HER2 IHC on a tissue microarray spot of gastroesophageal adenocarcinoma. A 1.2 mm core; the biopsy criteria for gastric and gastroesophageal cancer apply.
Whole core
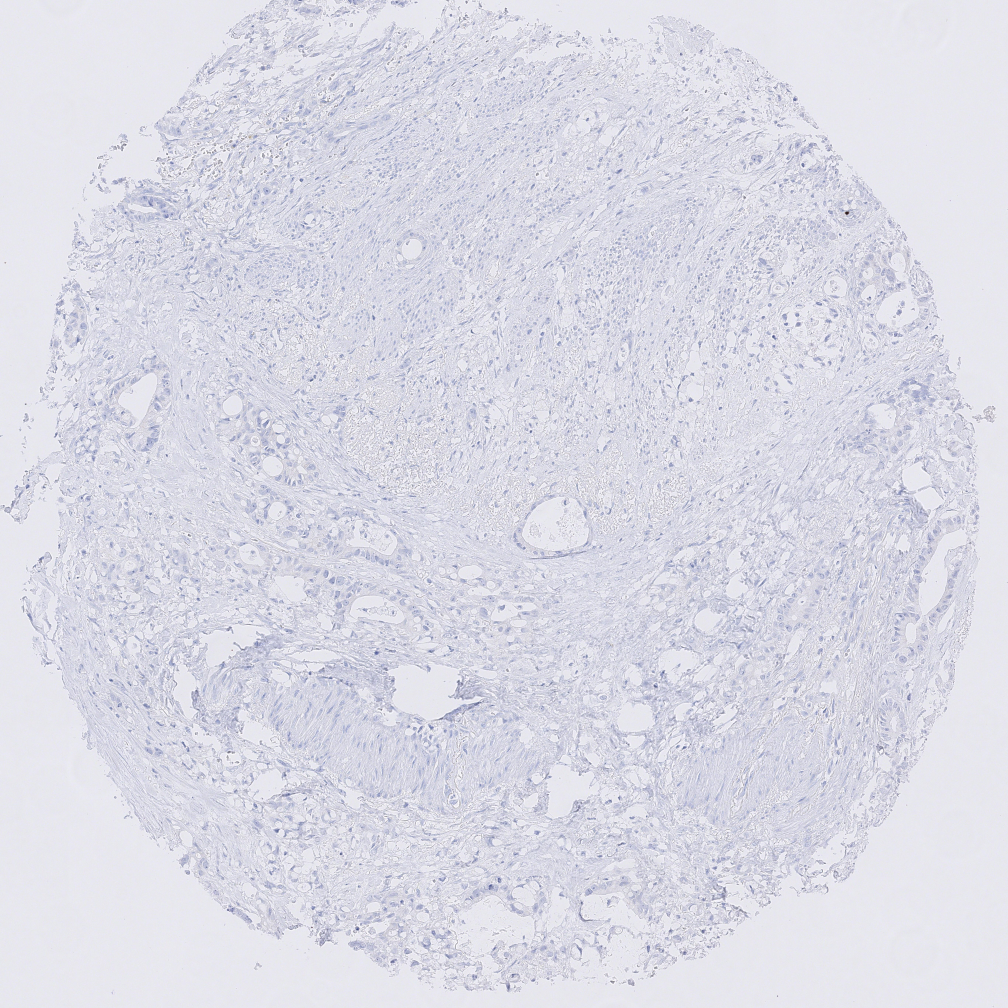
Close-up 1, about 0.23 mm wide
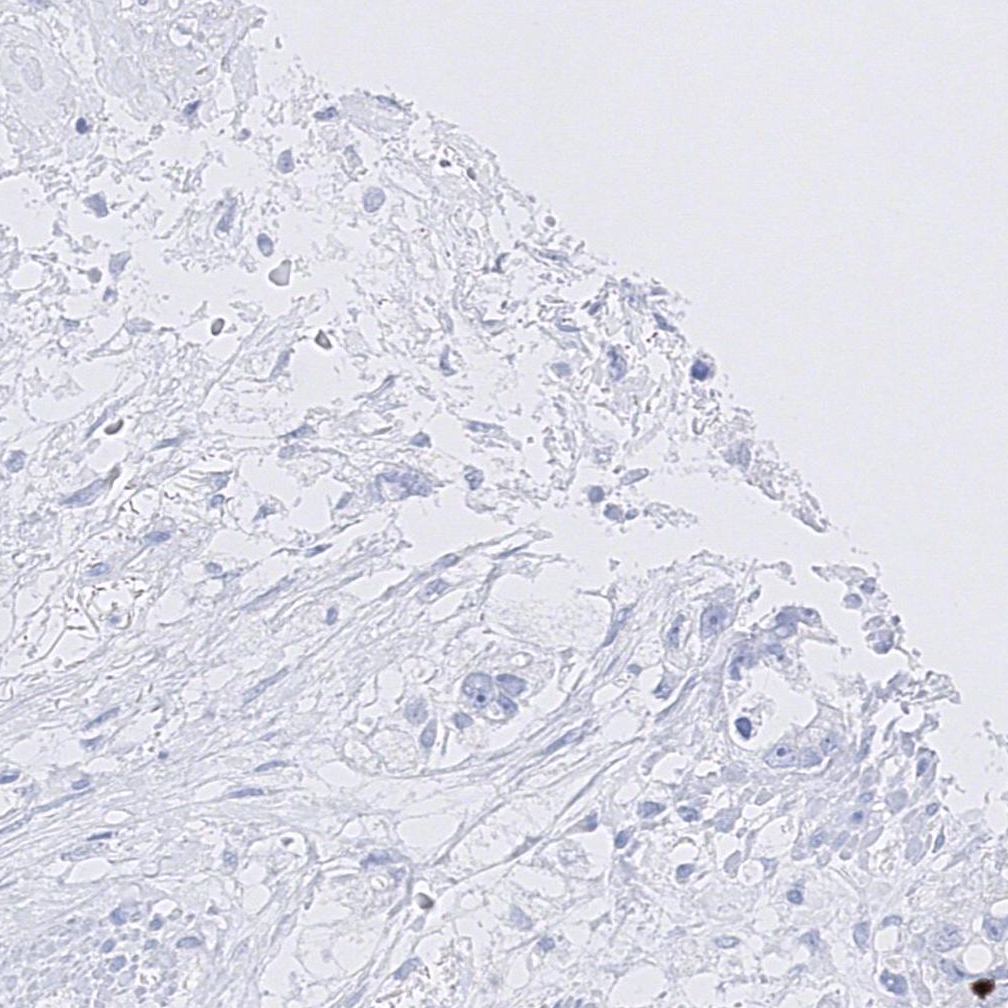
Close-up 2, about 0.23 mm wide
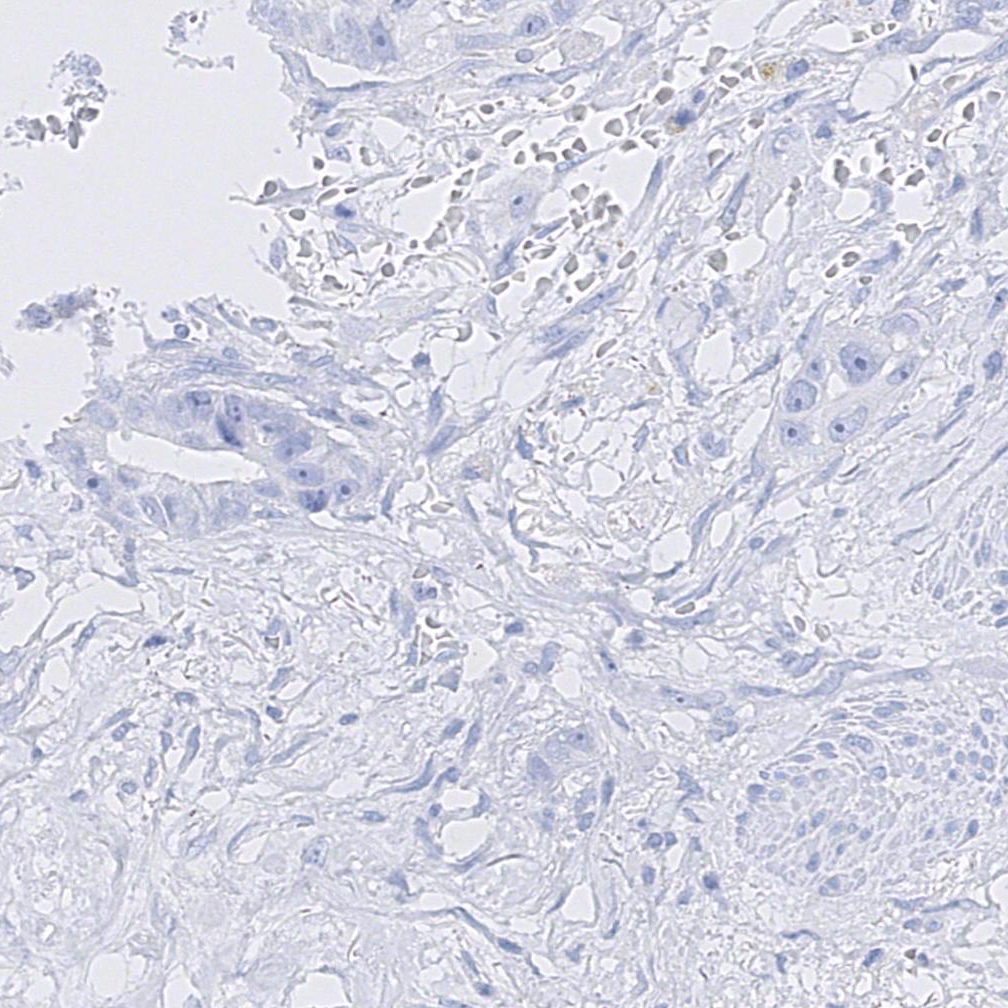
HER2 status: negative.